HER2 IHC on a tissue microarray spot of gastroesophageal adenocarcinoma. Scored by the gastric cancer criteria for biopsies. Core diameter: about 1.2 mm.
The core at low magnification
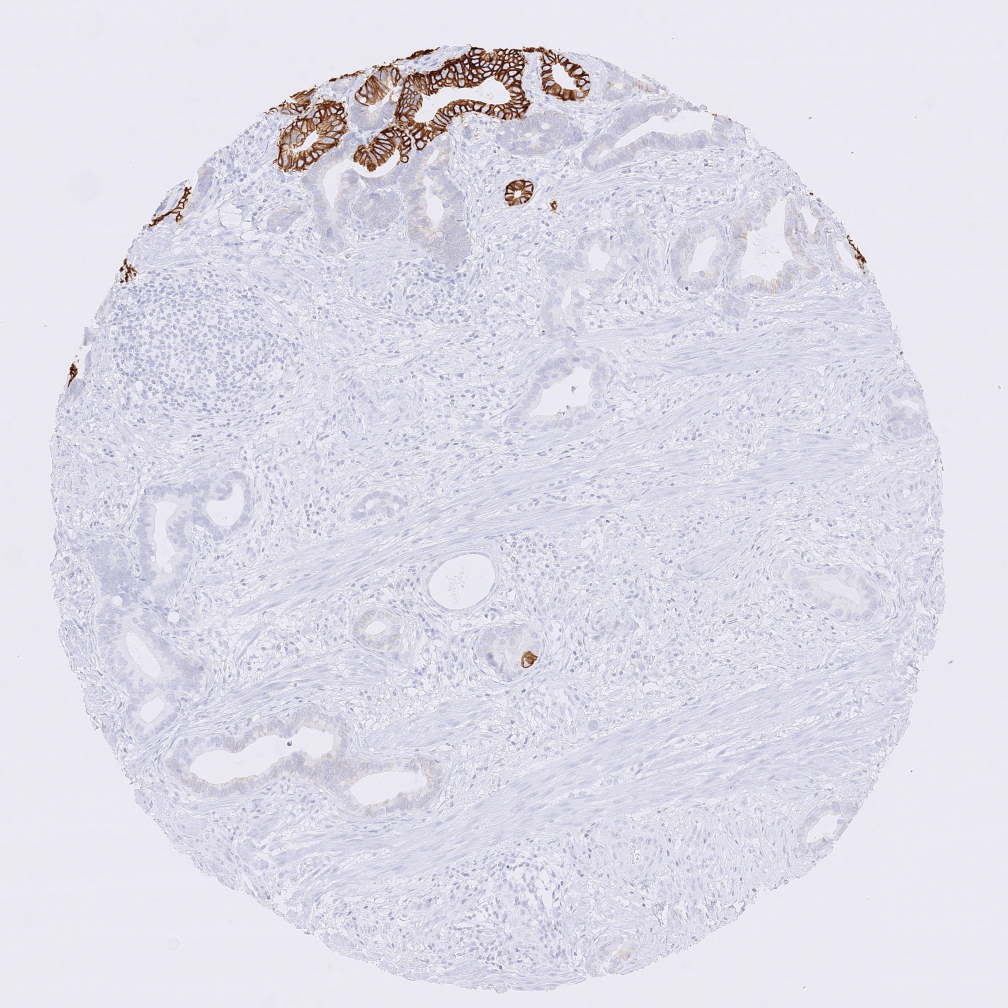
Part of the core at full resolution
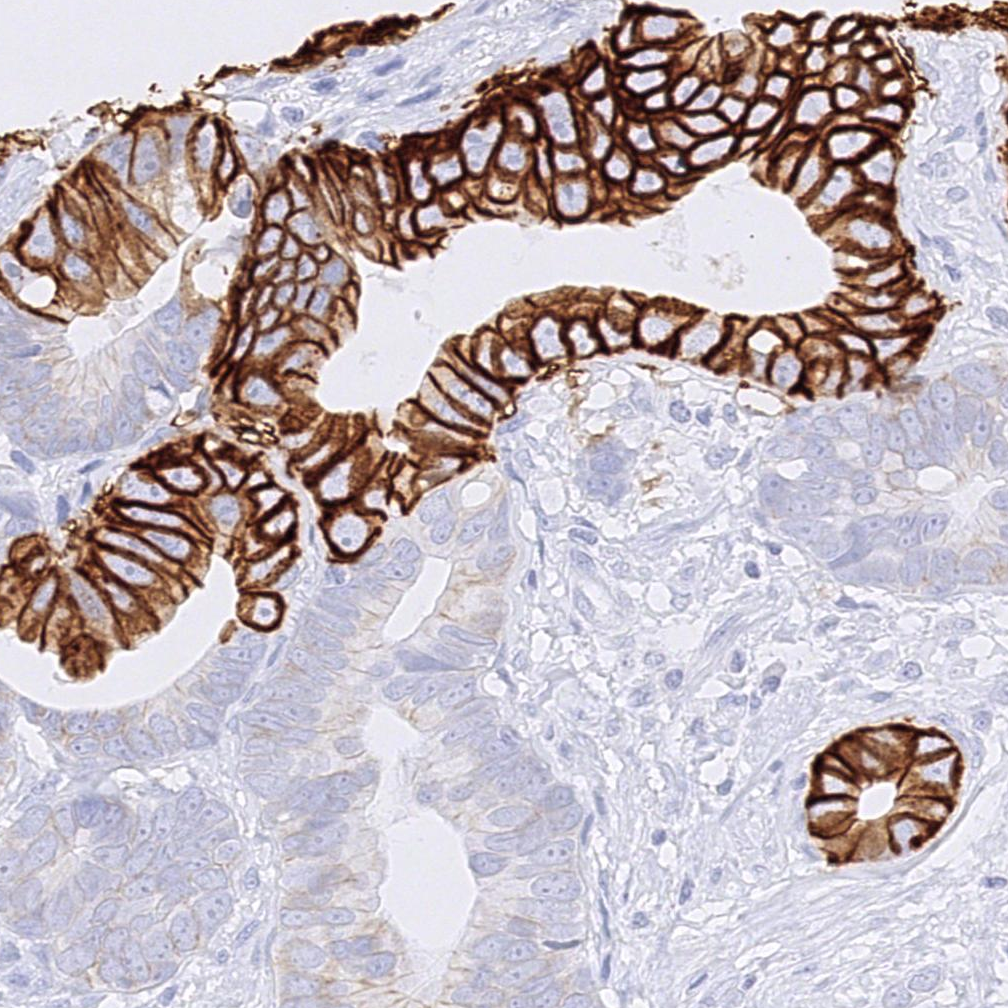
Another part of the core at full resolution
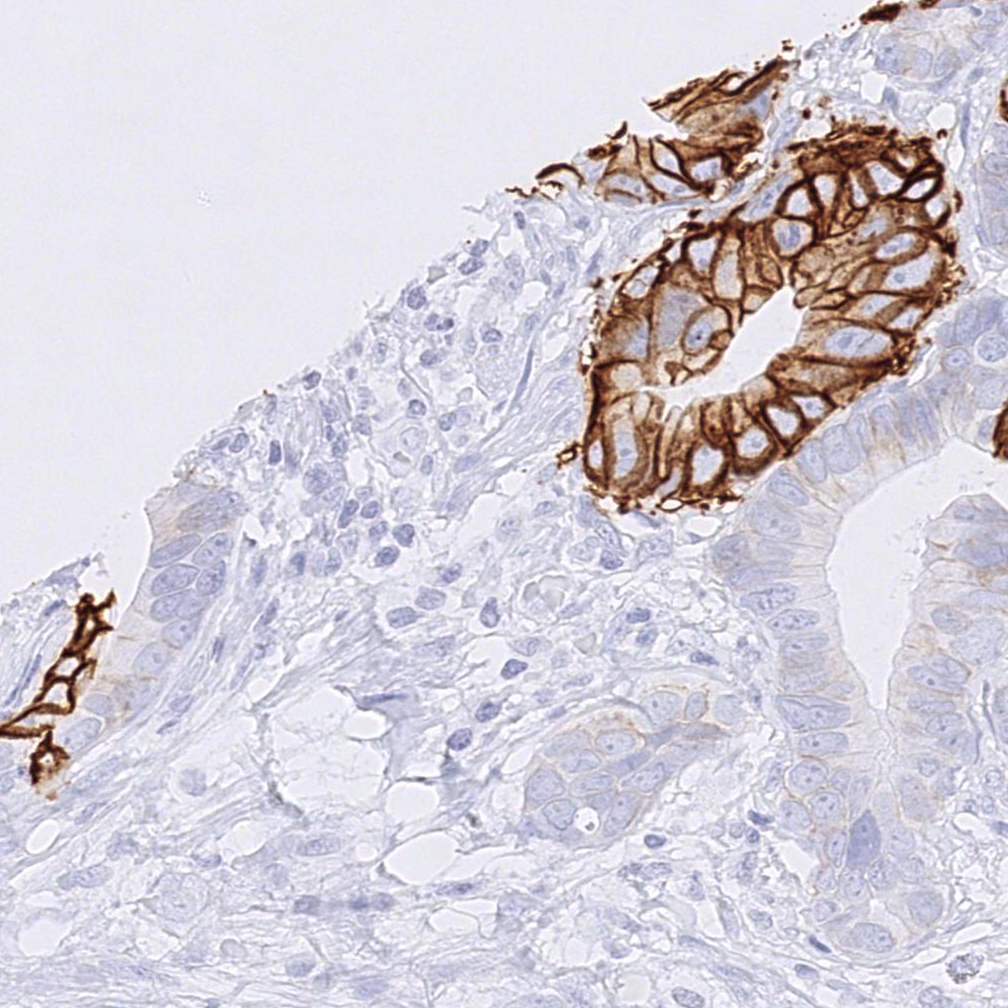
Positive for HER2 by immunohistochemistry (score 3+).